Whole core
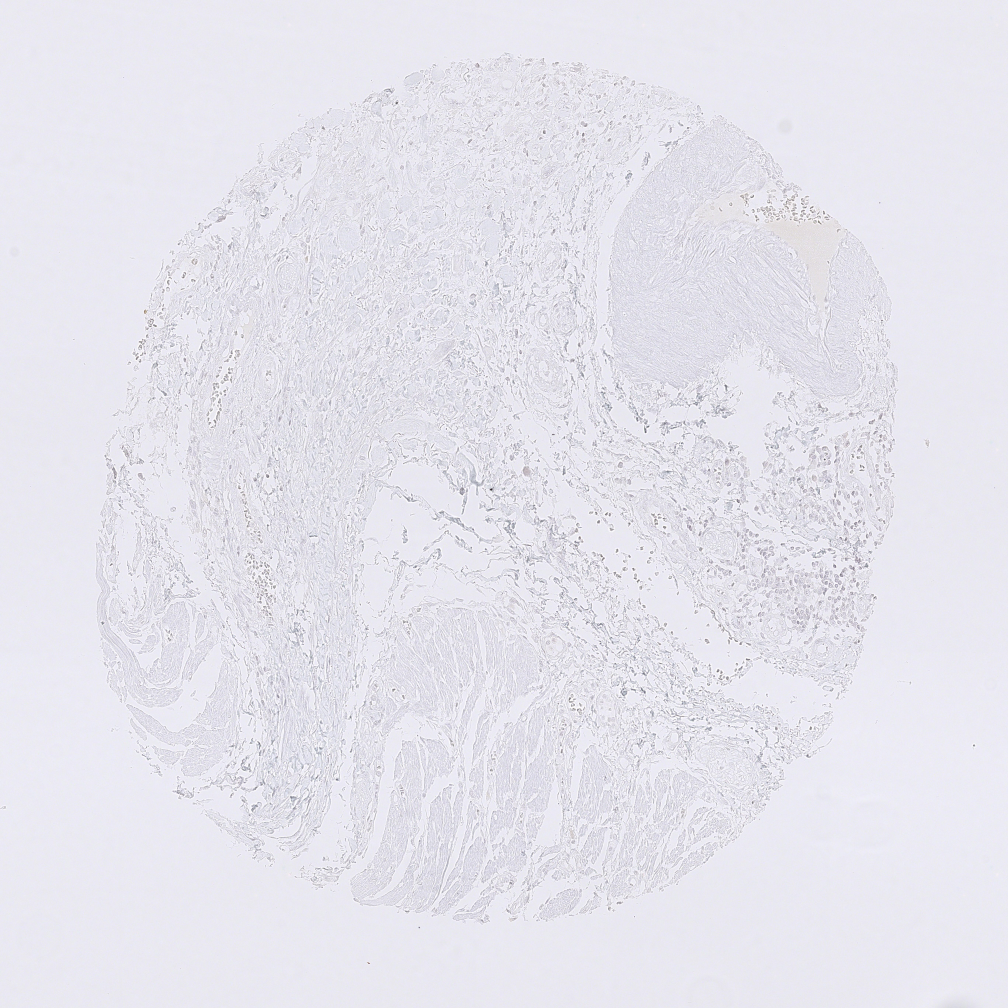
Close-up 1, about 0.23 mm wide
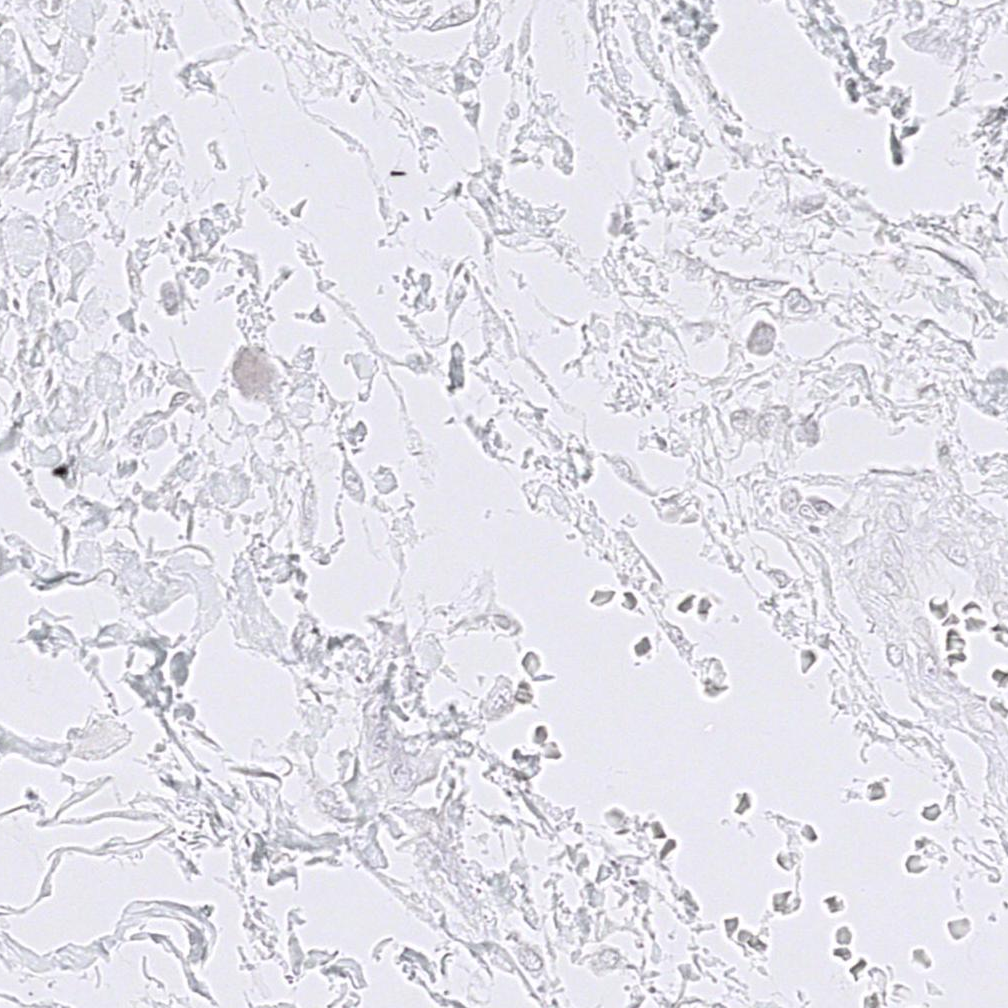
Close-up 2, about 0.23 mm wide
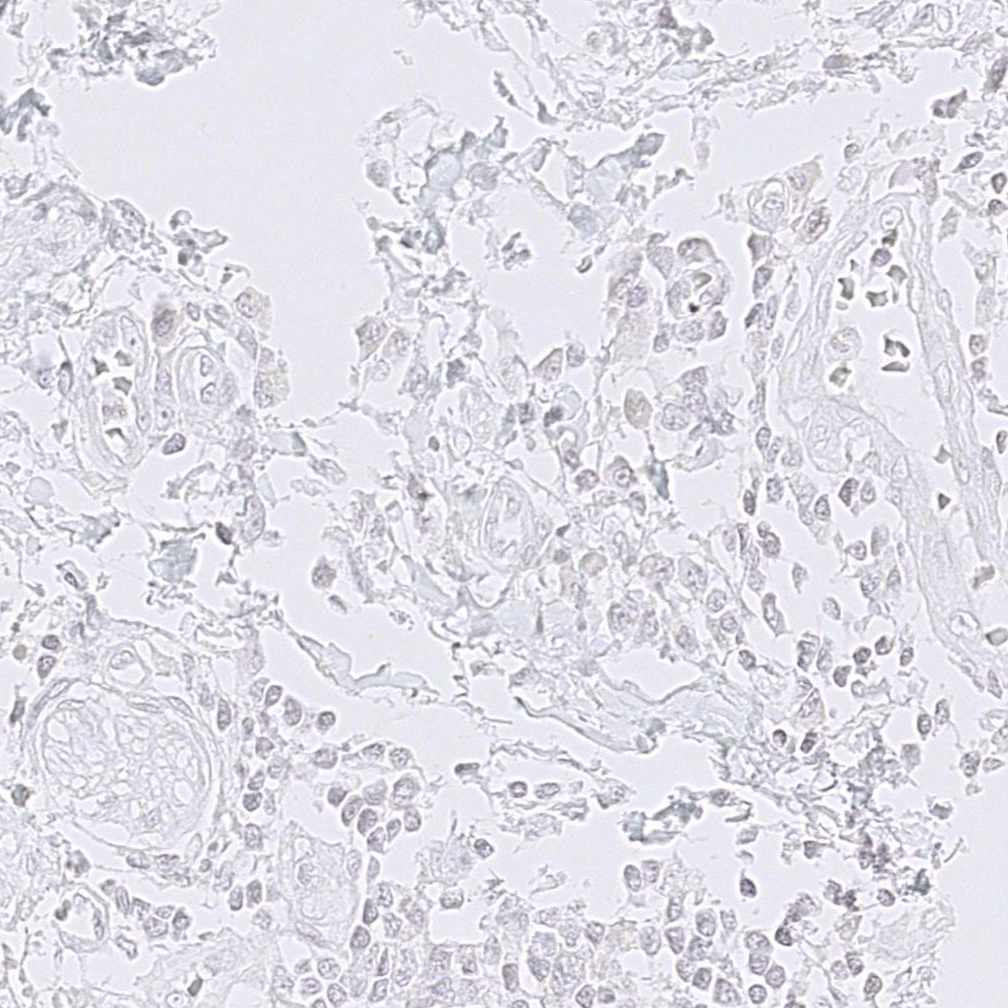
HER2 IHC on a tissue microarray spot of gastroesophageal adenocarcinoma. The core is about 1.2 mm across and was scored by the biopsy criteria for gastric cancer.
HER2 score: 0 (negative).